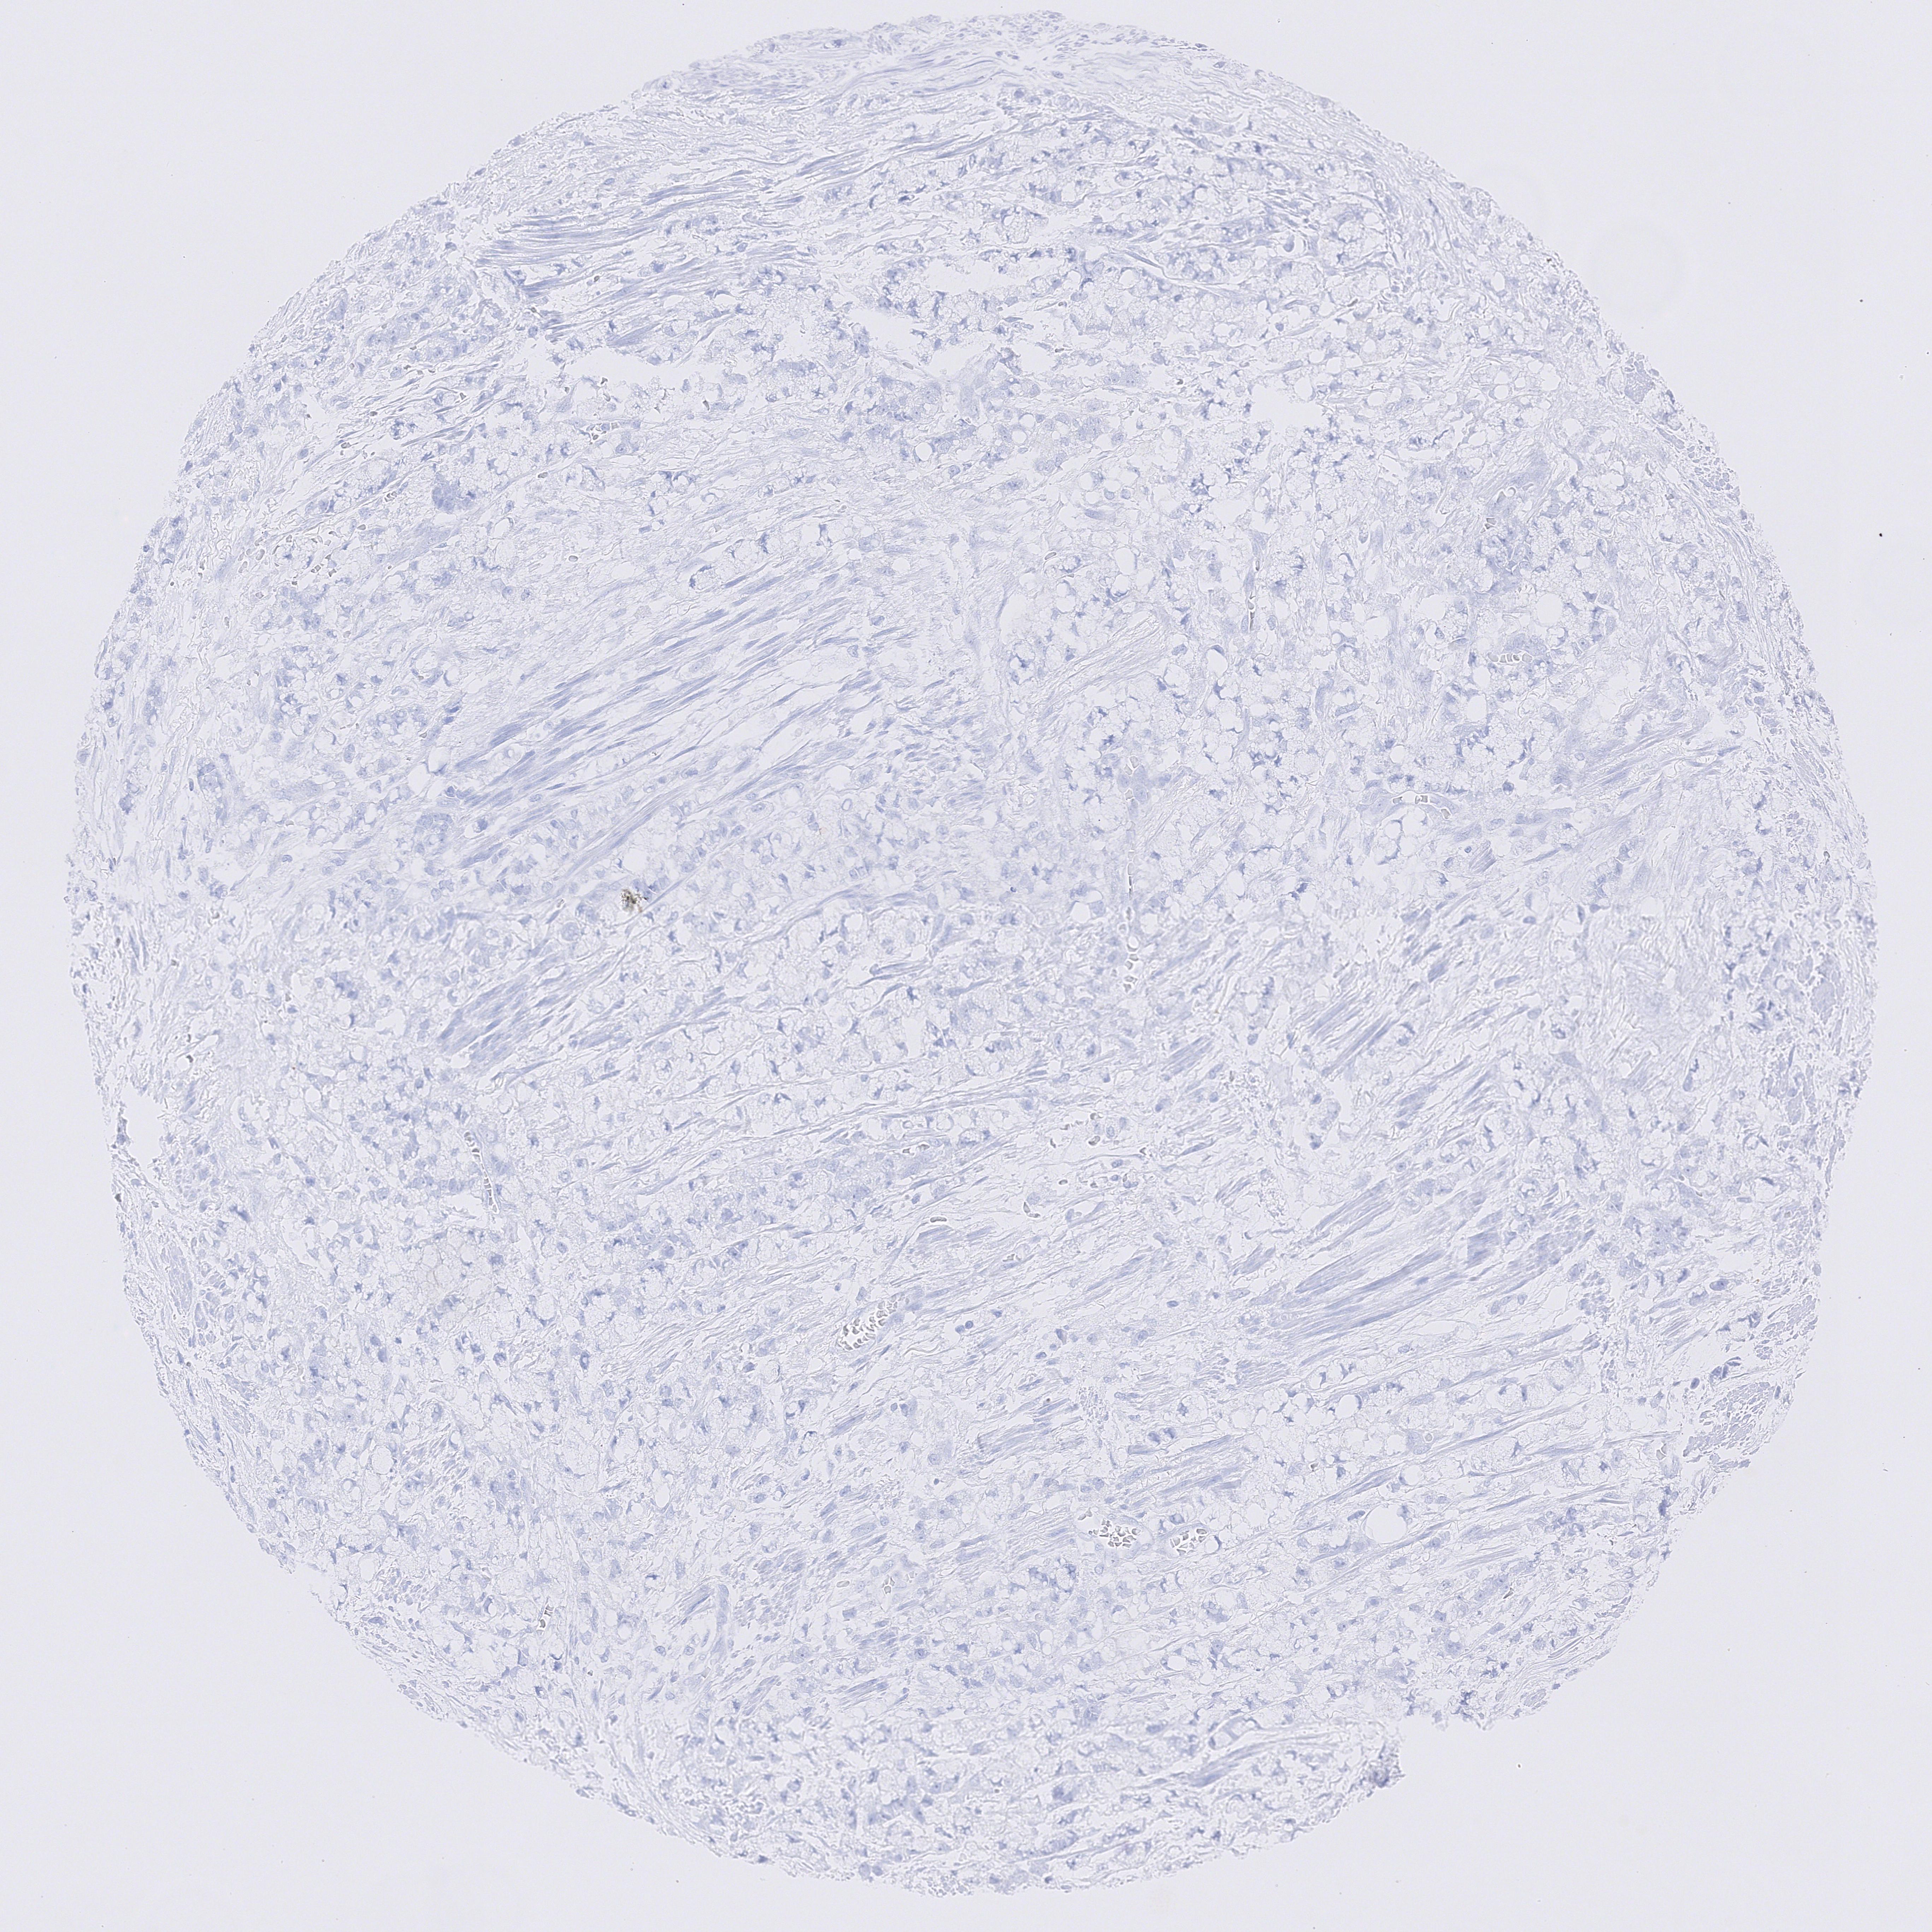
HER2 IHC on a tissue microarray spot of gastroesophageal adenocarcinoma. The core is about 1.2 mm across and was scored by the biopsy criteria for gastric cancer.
{"her2_ihc_score": "0", "interpretation": "negative"}